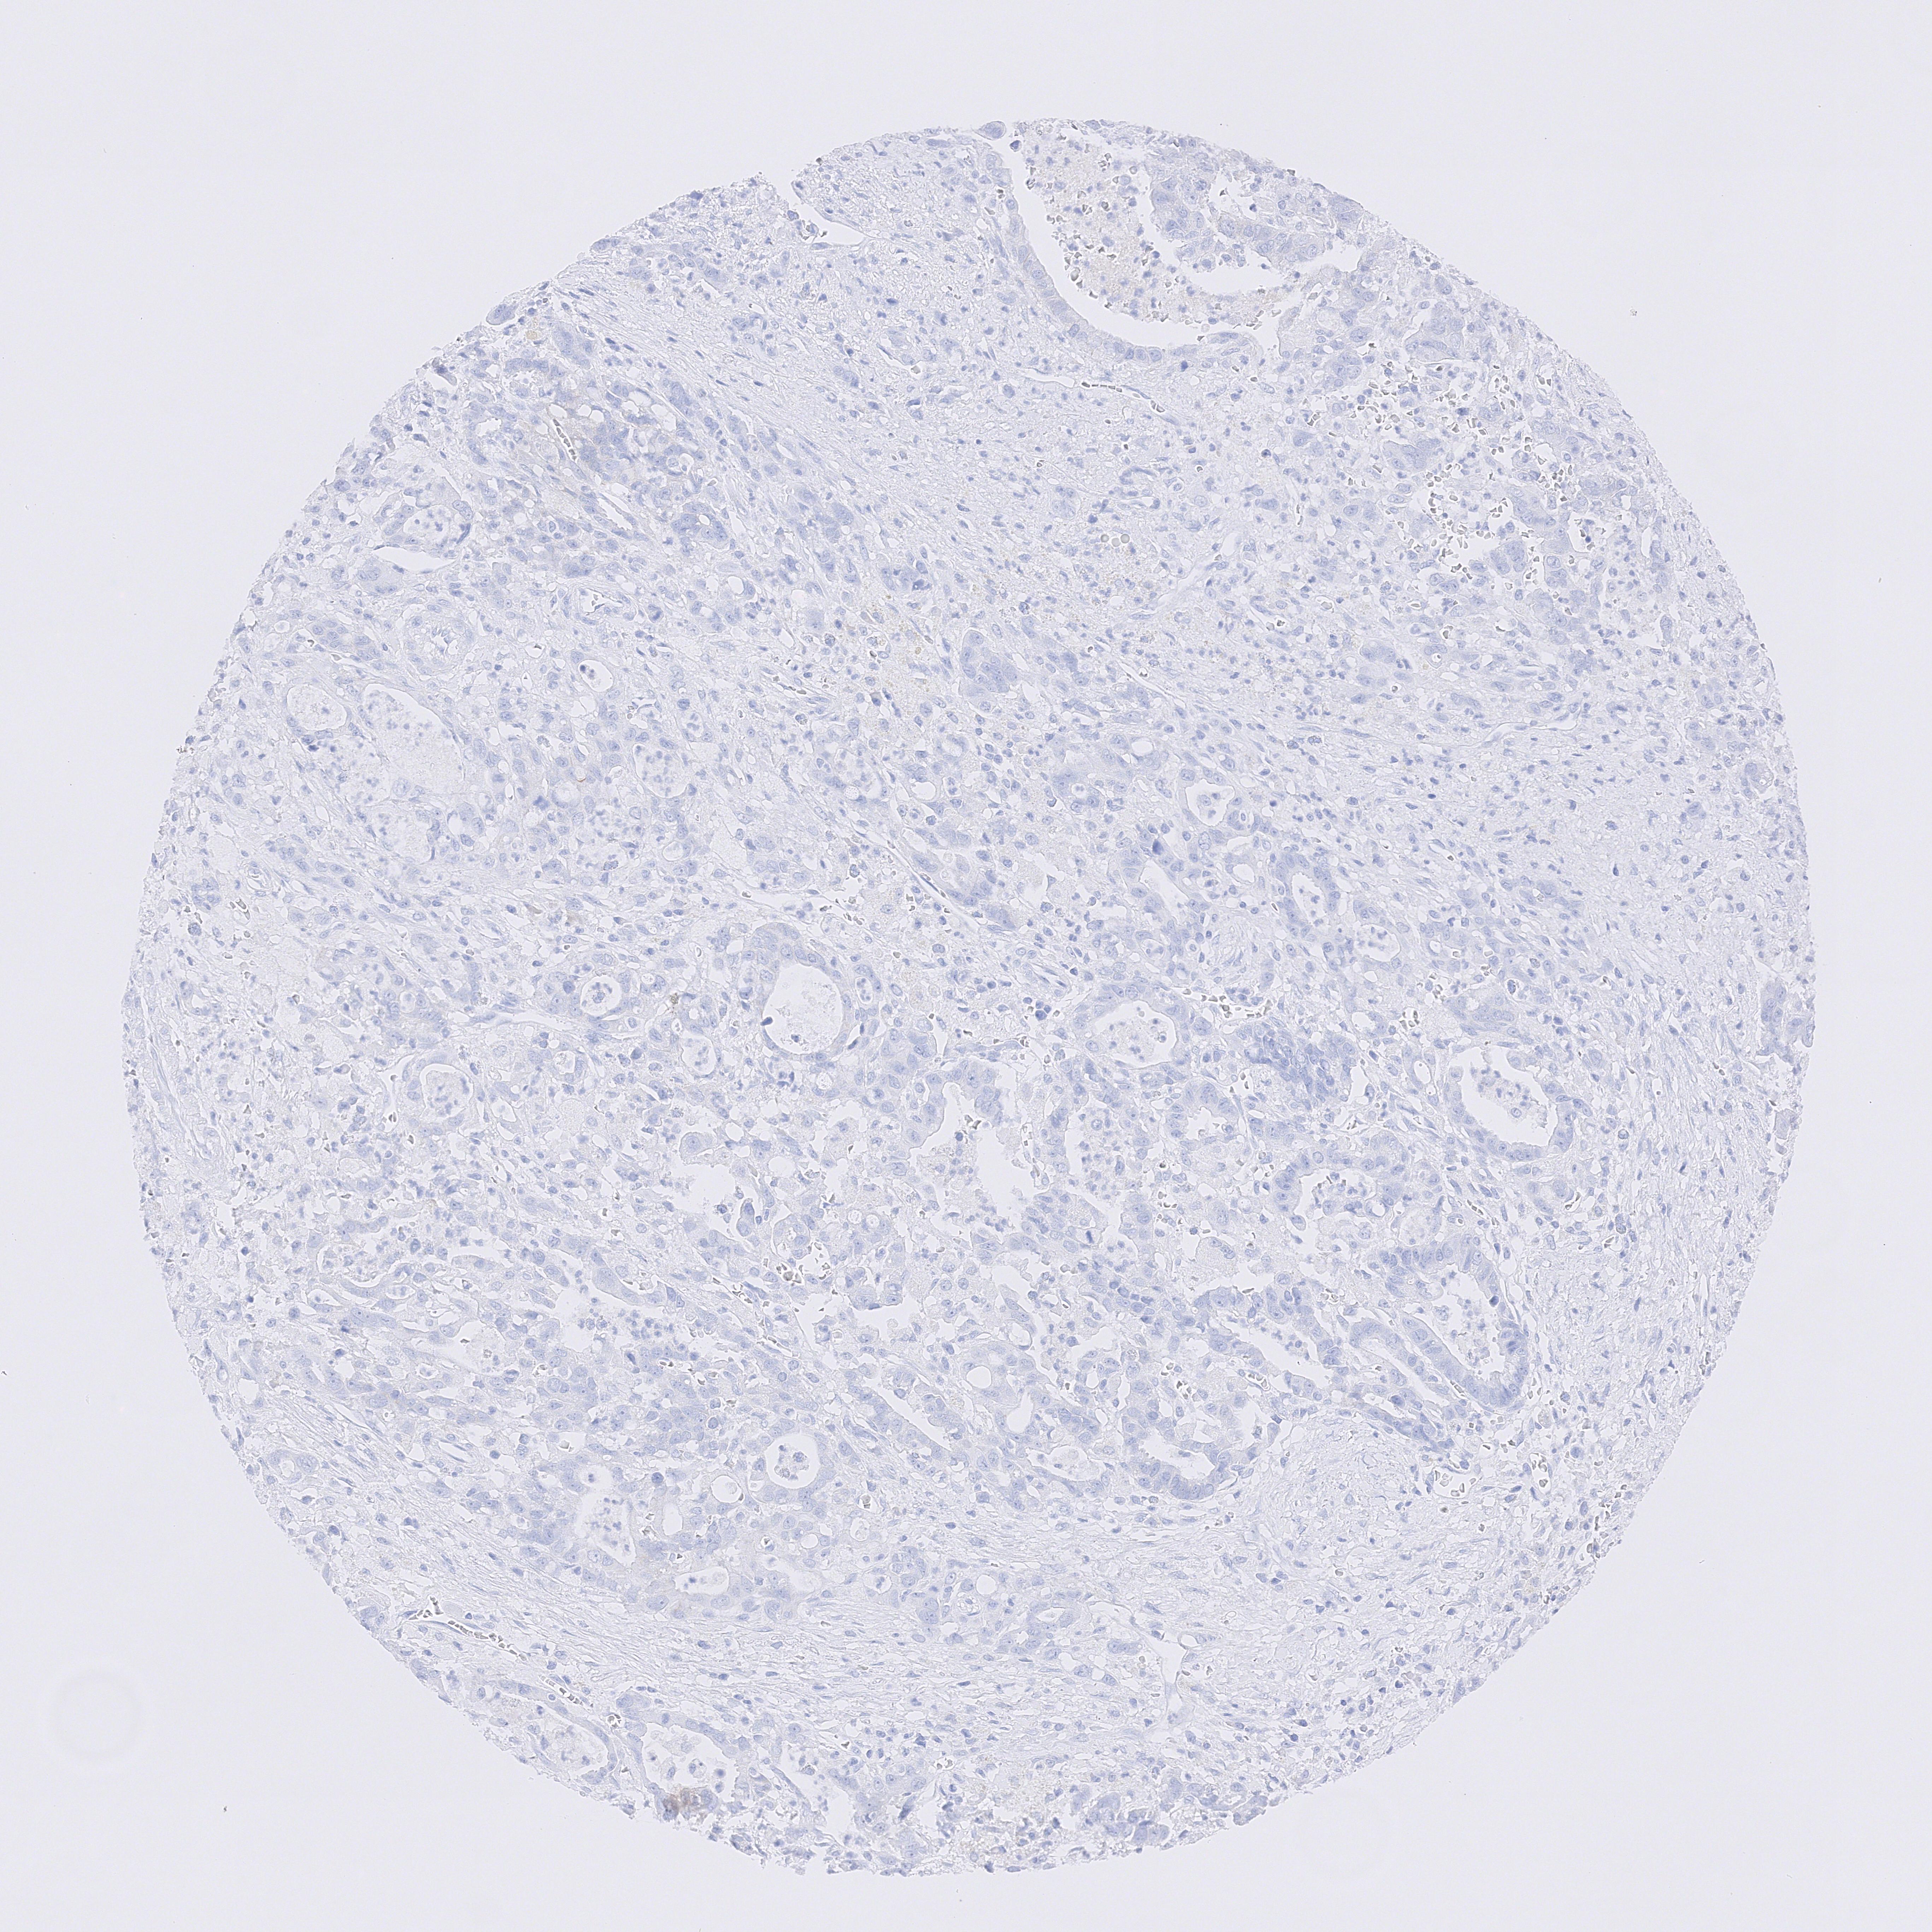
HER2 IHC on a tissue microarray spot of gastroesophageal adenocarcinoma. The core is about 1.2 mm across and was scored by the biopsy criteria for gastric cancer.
IHC score 0, negative.